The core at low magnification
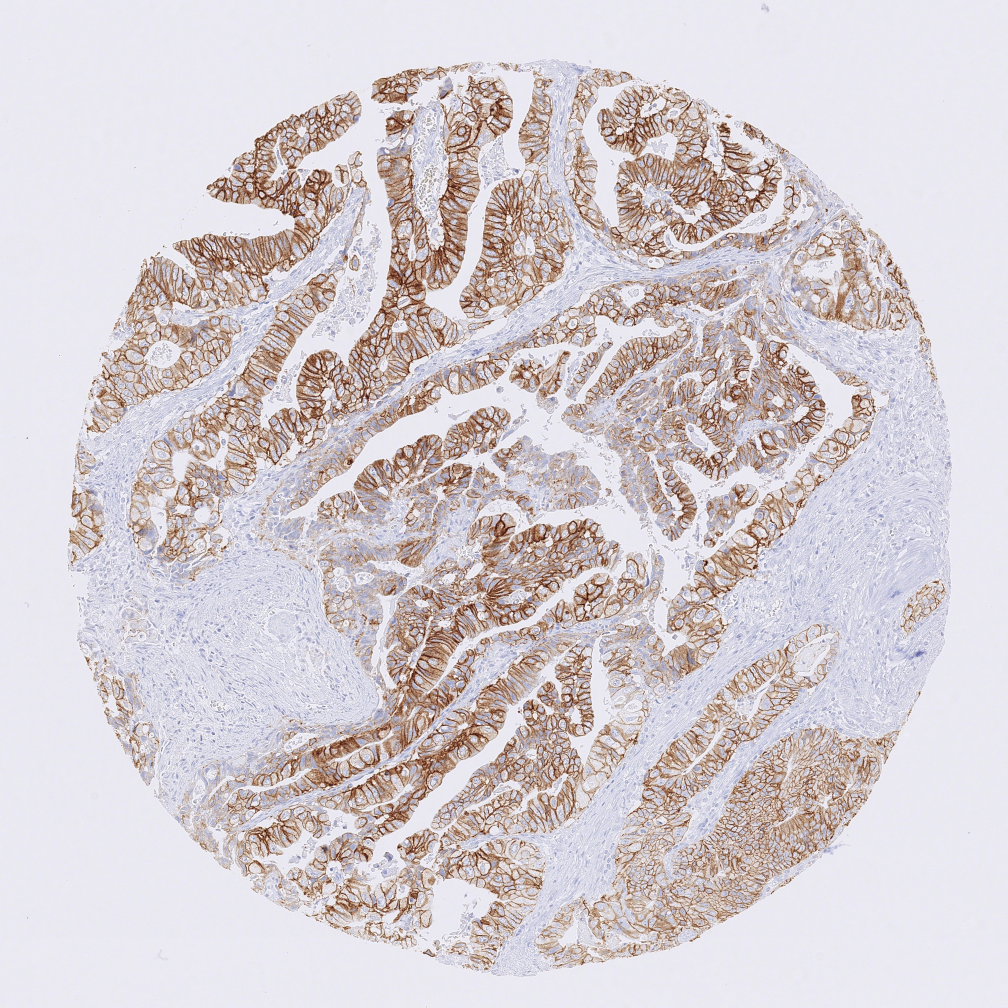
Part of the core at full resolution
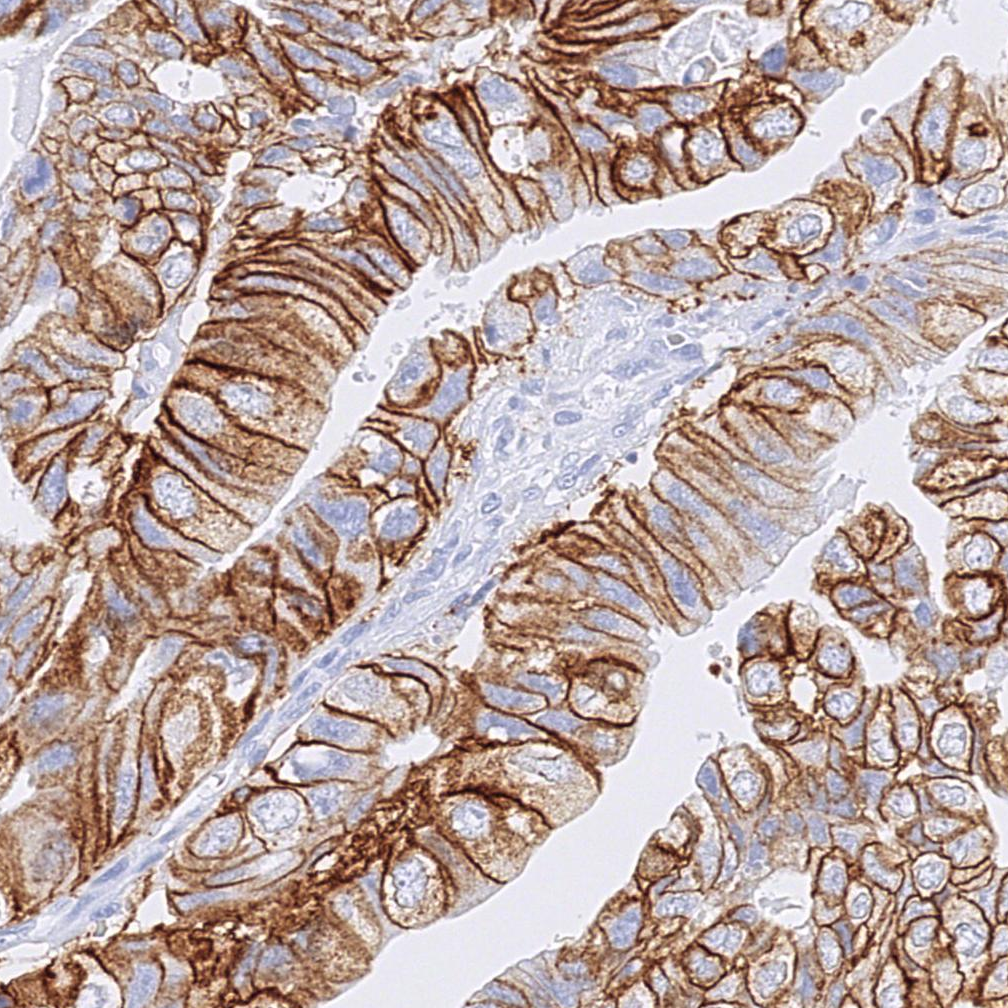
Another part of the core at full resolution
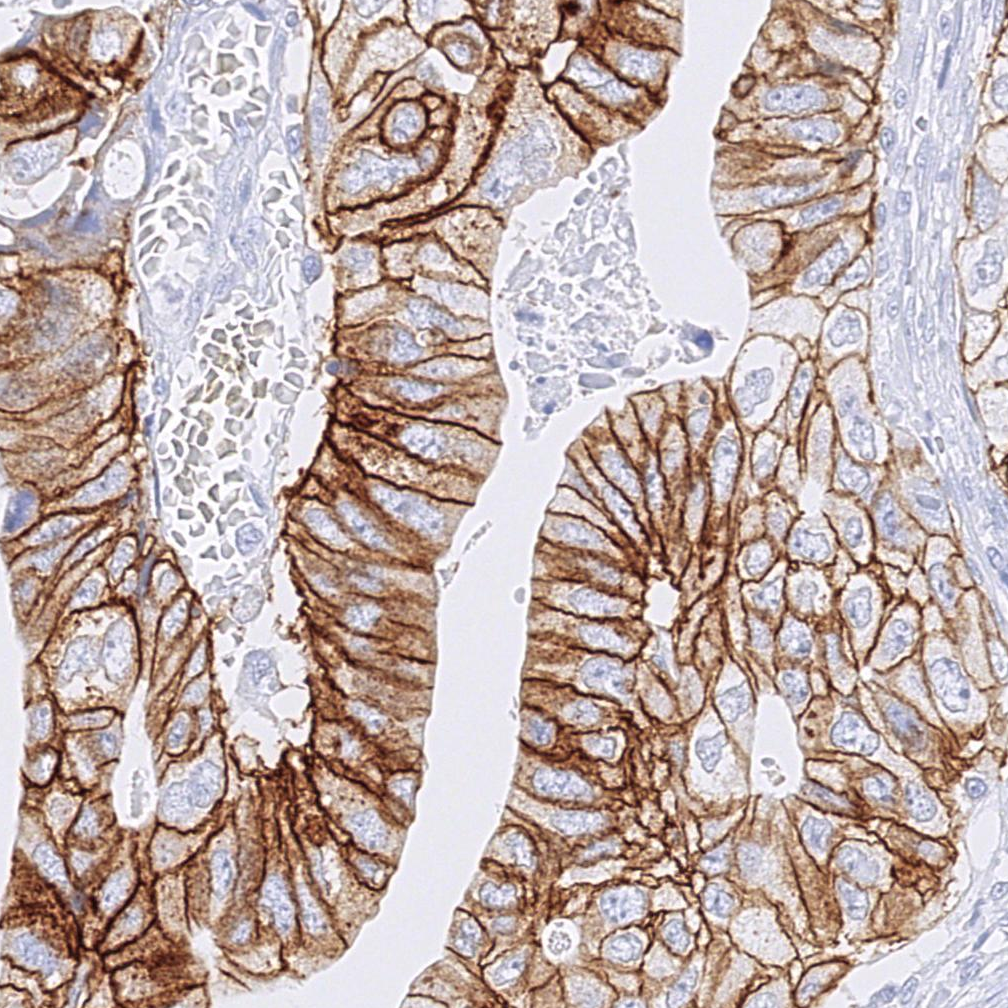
Gastroesophageal adenocarcinoma stained for HER2.
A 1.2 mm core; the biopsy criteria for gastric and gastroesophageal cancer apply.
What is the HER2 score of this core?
IHC score: 3+, positive. This score means strong complete, basolateral or lateral membrane staining in a group of at least 5 tumor cells.